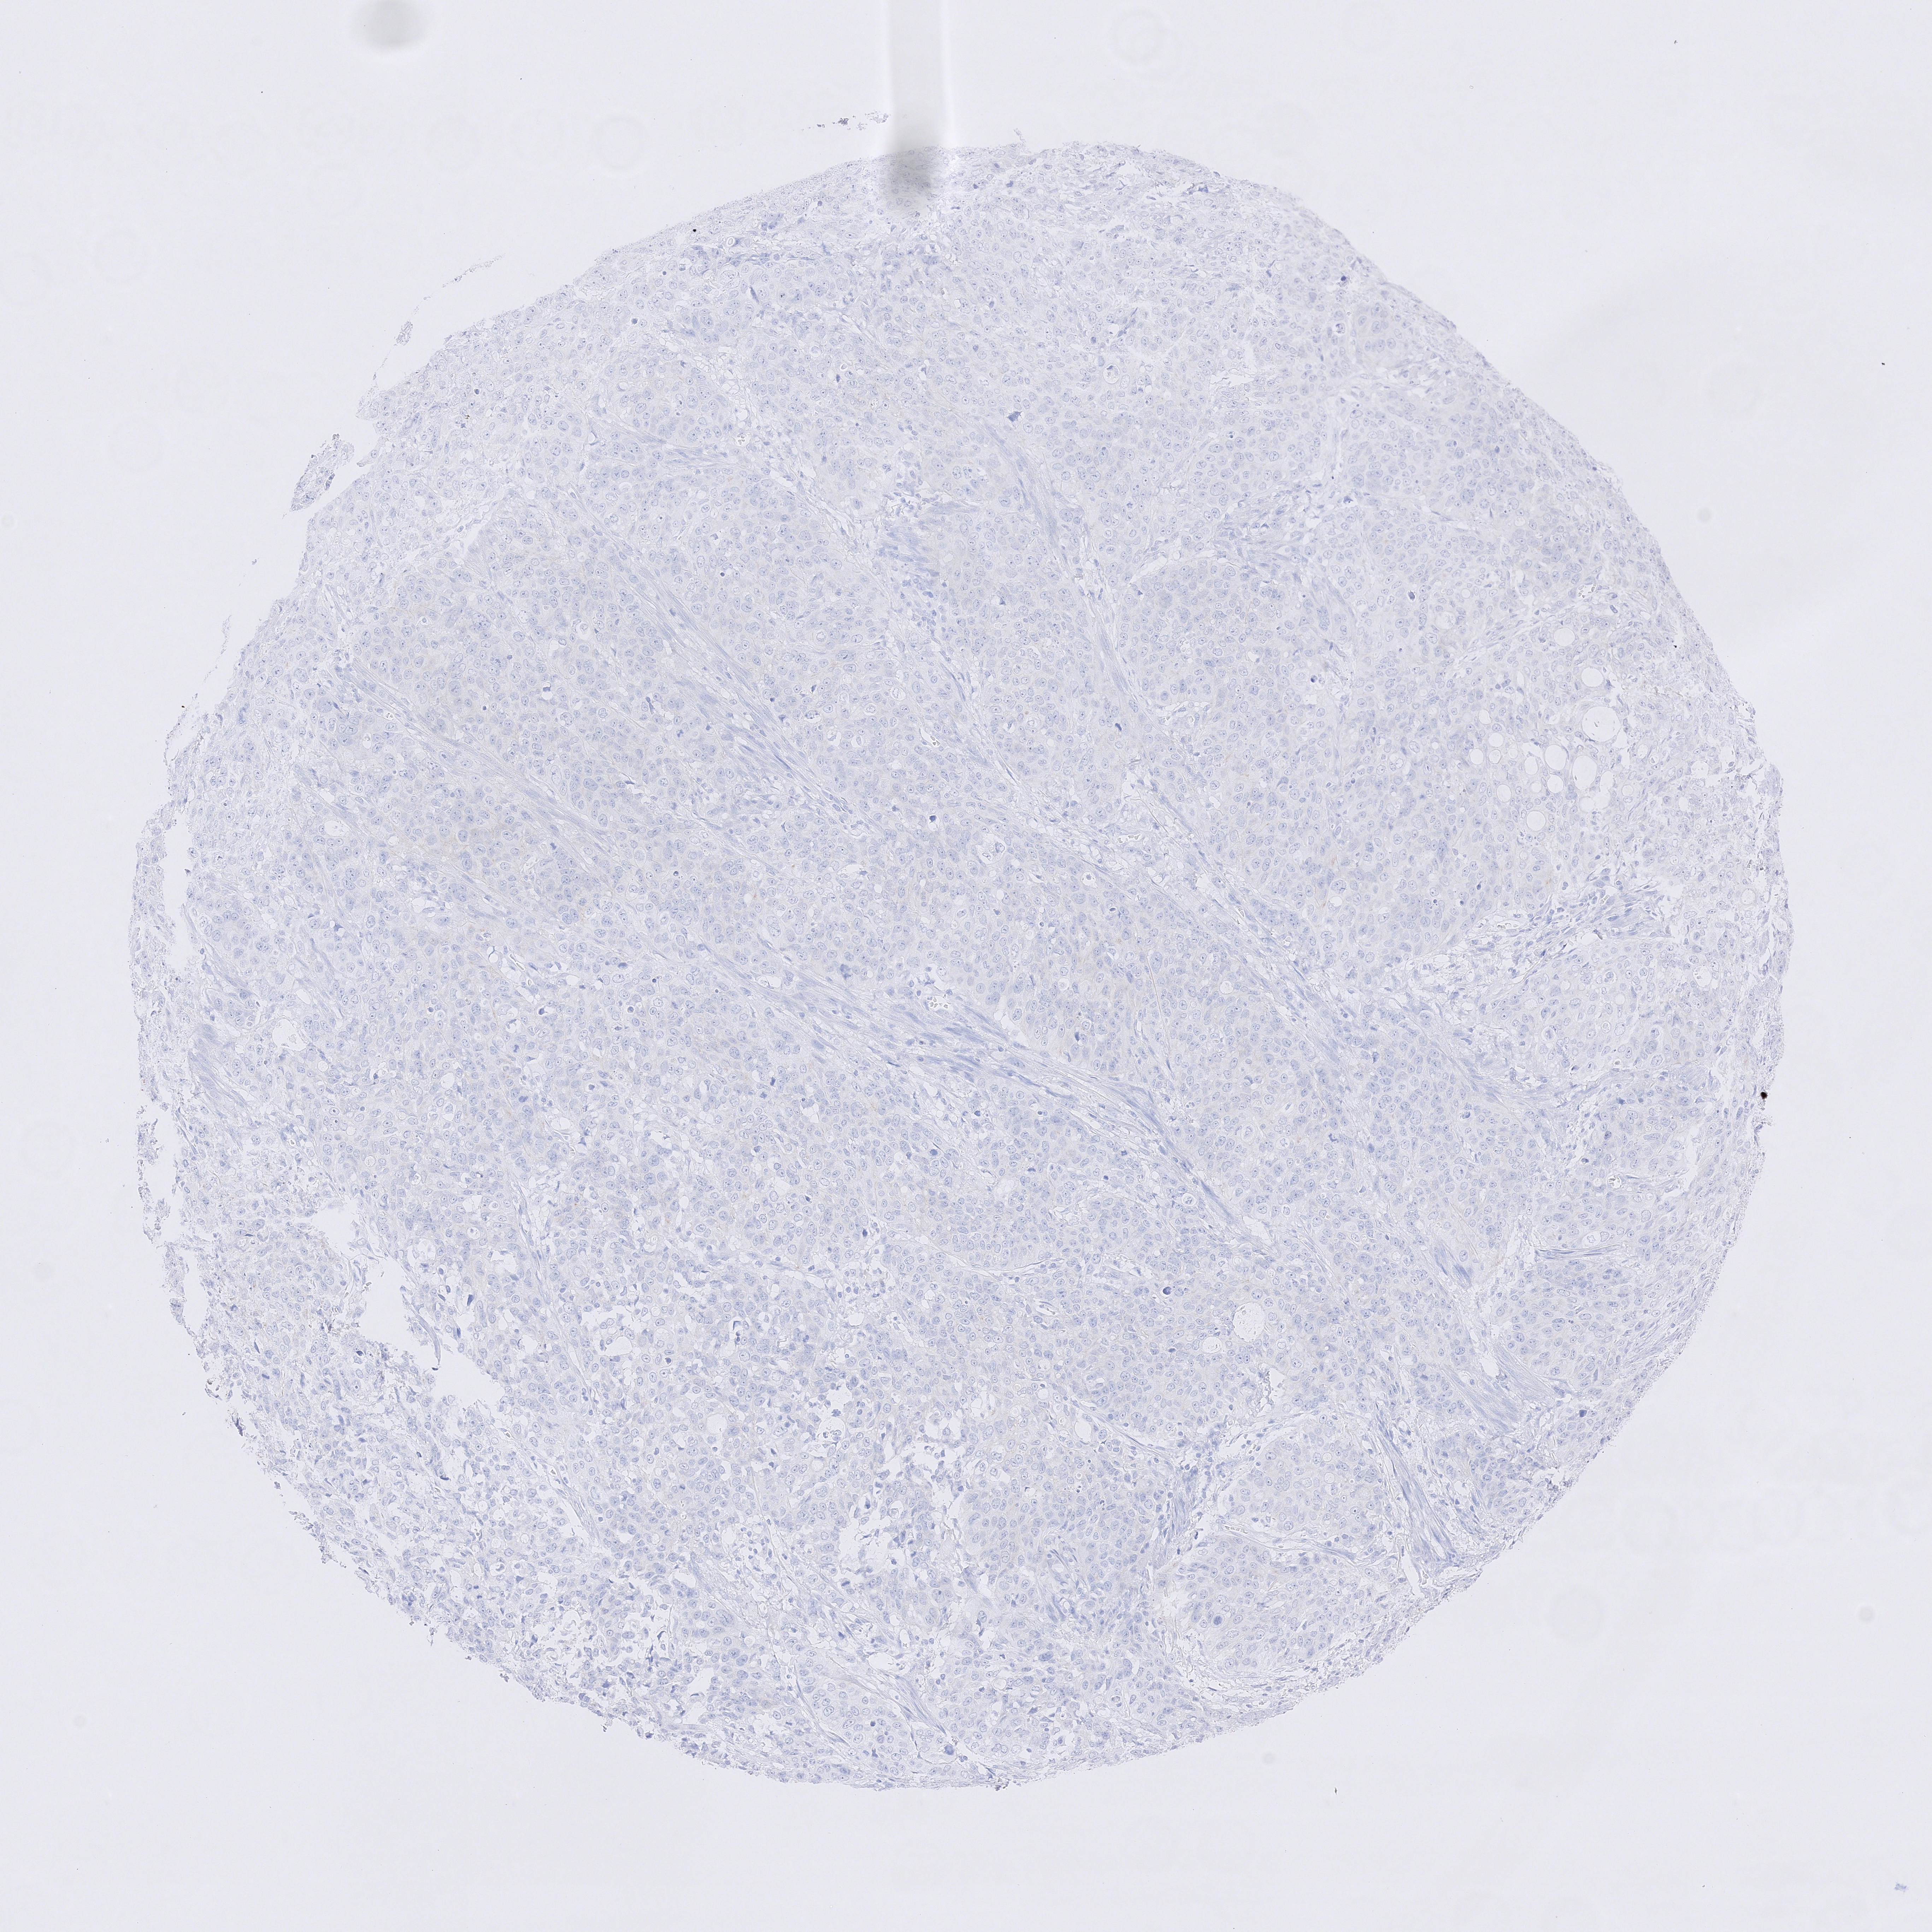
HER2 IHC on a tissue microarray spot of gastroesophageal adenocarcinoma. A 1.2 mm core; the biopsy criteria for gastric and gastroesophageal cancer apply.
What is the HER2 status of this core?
This core's HER2 status is negative.